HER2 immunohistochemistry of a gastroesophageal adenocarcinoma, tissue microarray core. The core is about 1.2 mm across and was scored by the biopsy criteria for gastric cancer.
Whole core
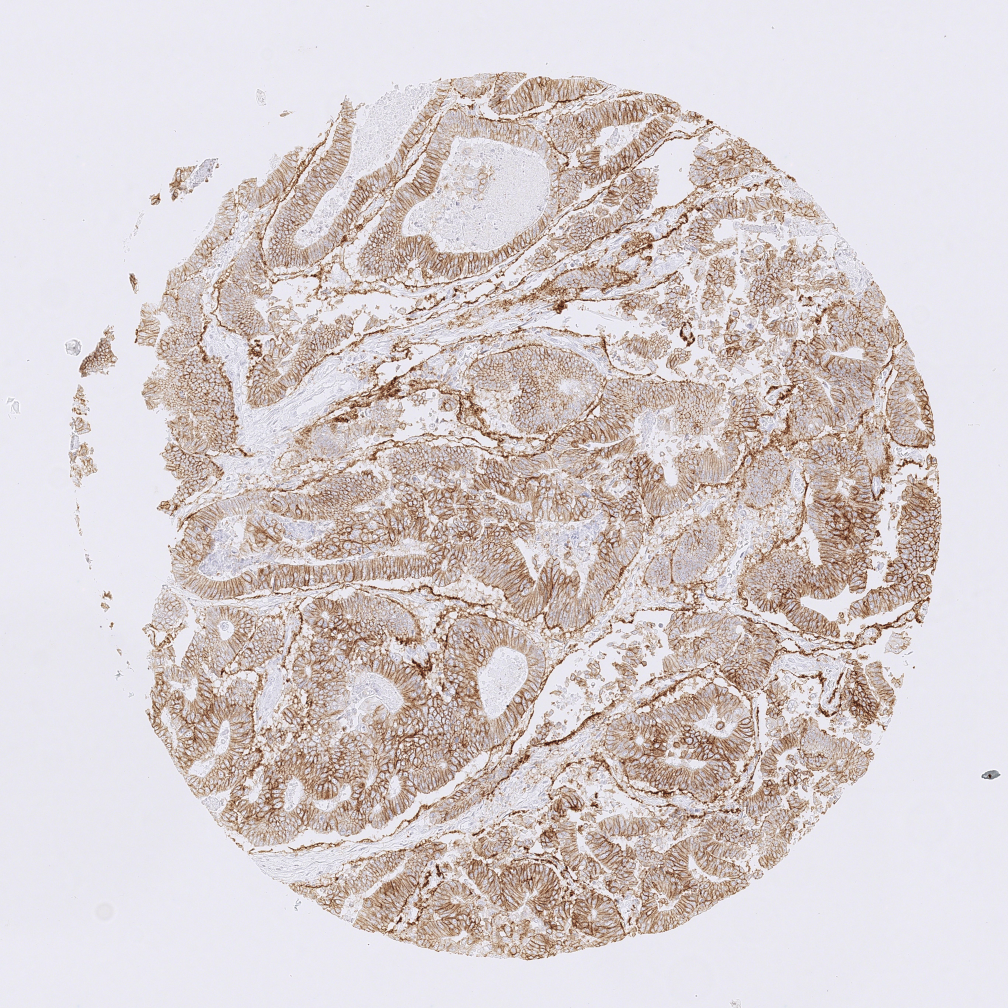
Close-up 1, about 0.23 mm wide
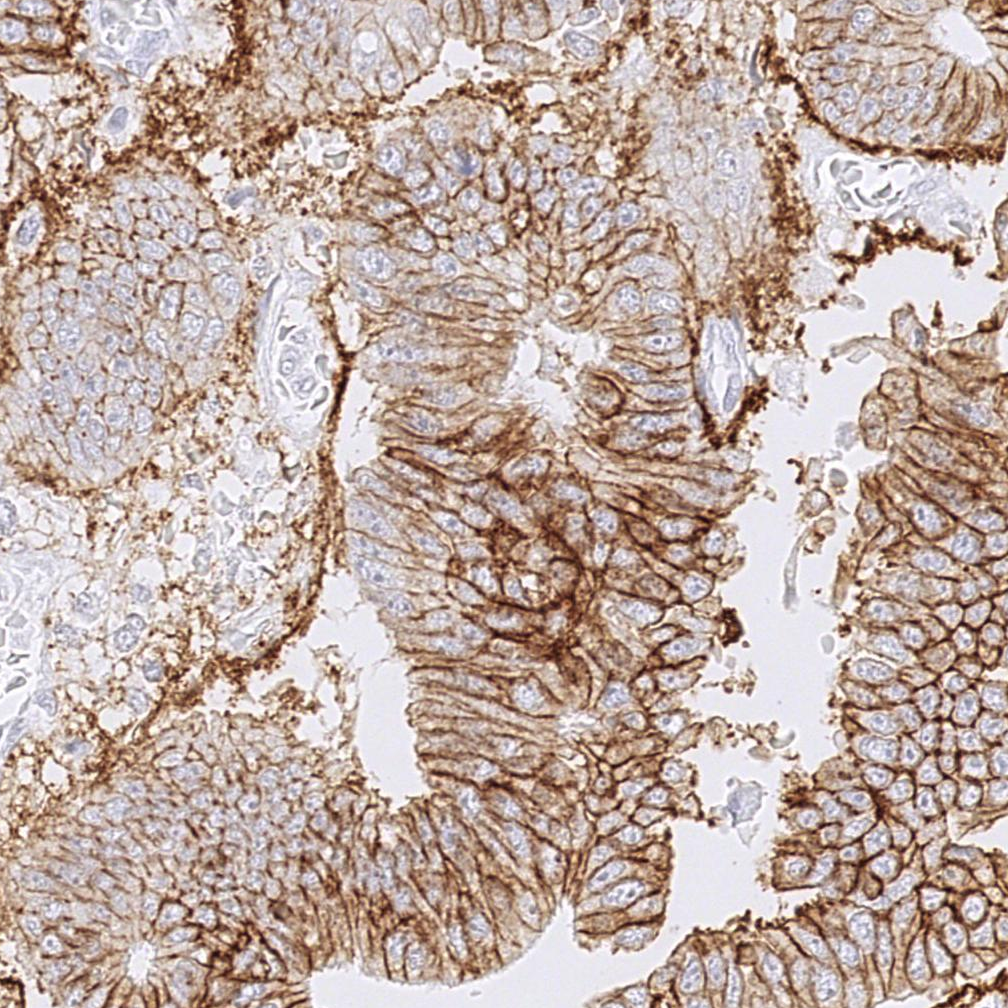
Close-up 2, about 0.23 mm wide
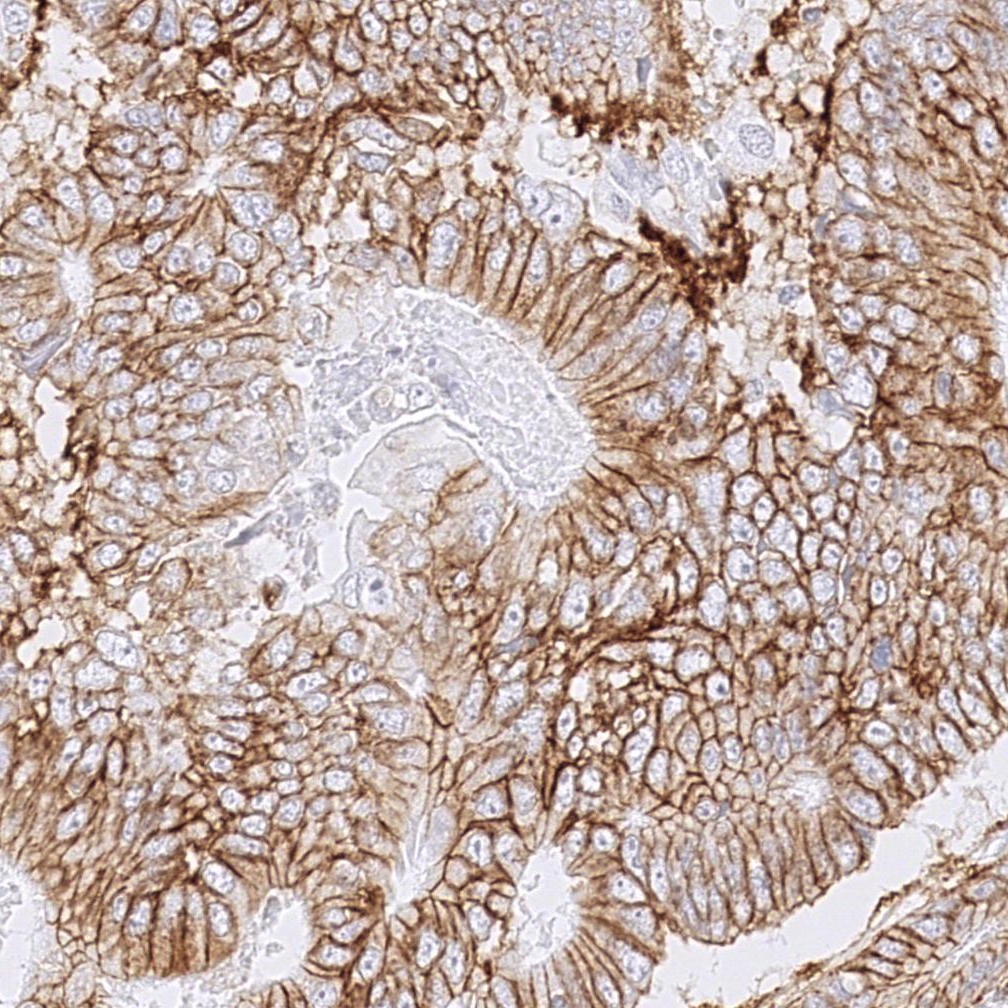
IHC score: 3+, positive. This score means strong complete, basolateral or lateral membrane staining in a group of at least 5 tumor cells.